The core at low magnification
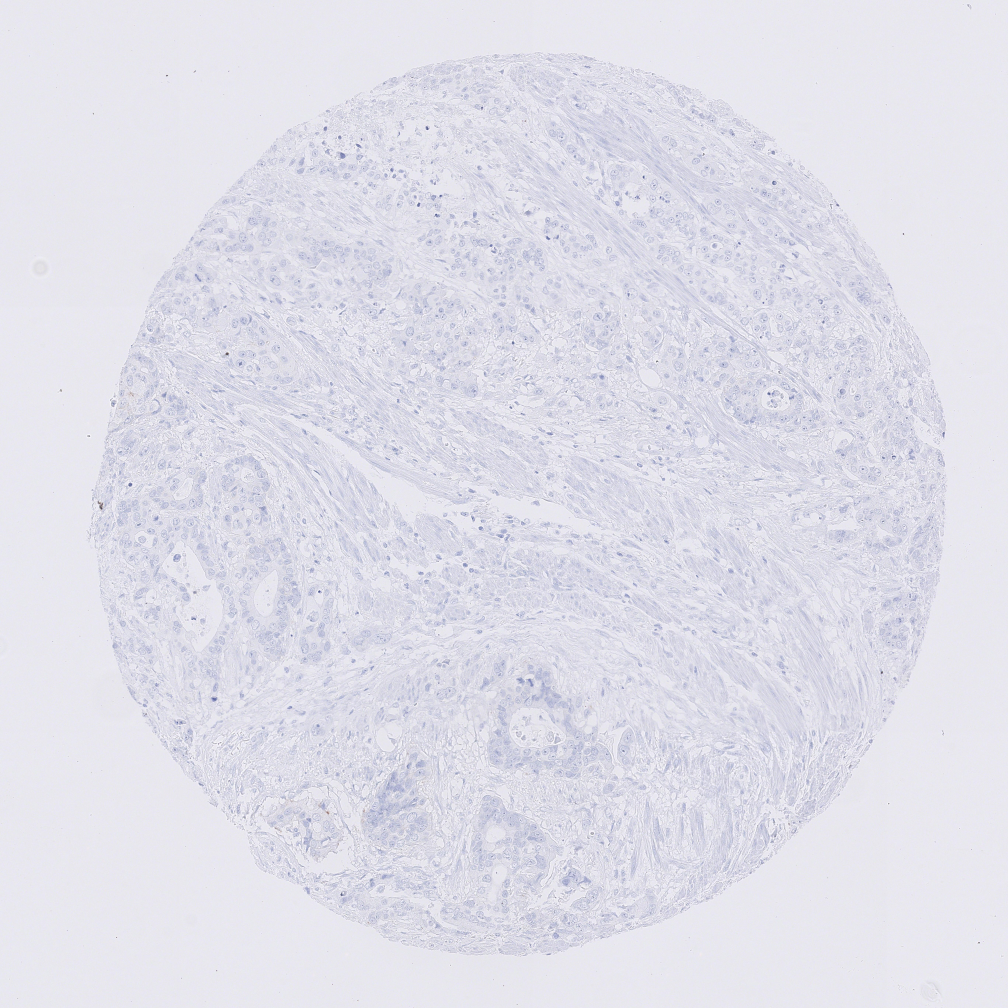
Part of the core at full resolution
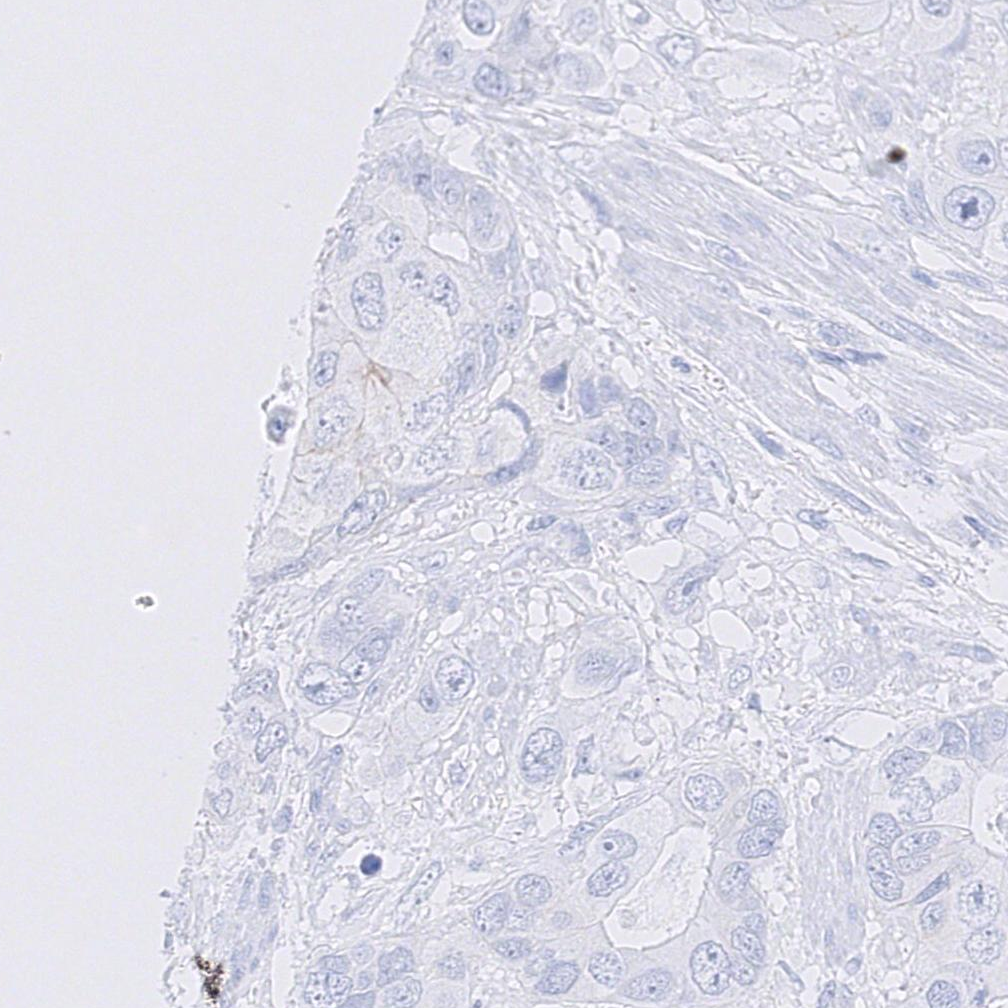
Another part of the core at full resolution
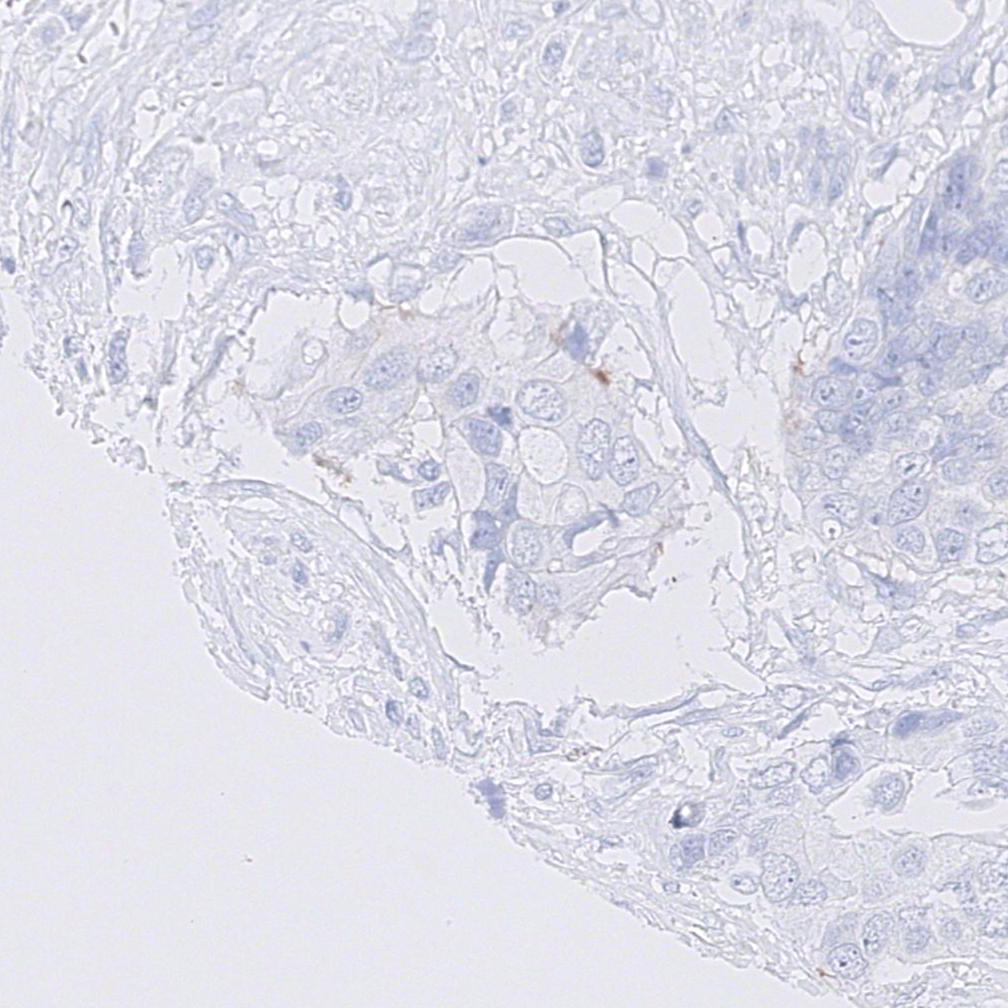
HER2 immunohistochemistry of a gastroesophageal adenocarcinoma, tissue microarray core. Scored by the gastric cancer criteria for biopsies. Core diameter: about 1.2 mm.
IHC score: 0
Interpretation: negative